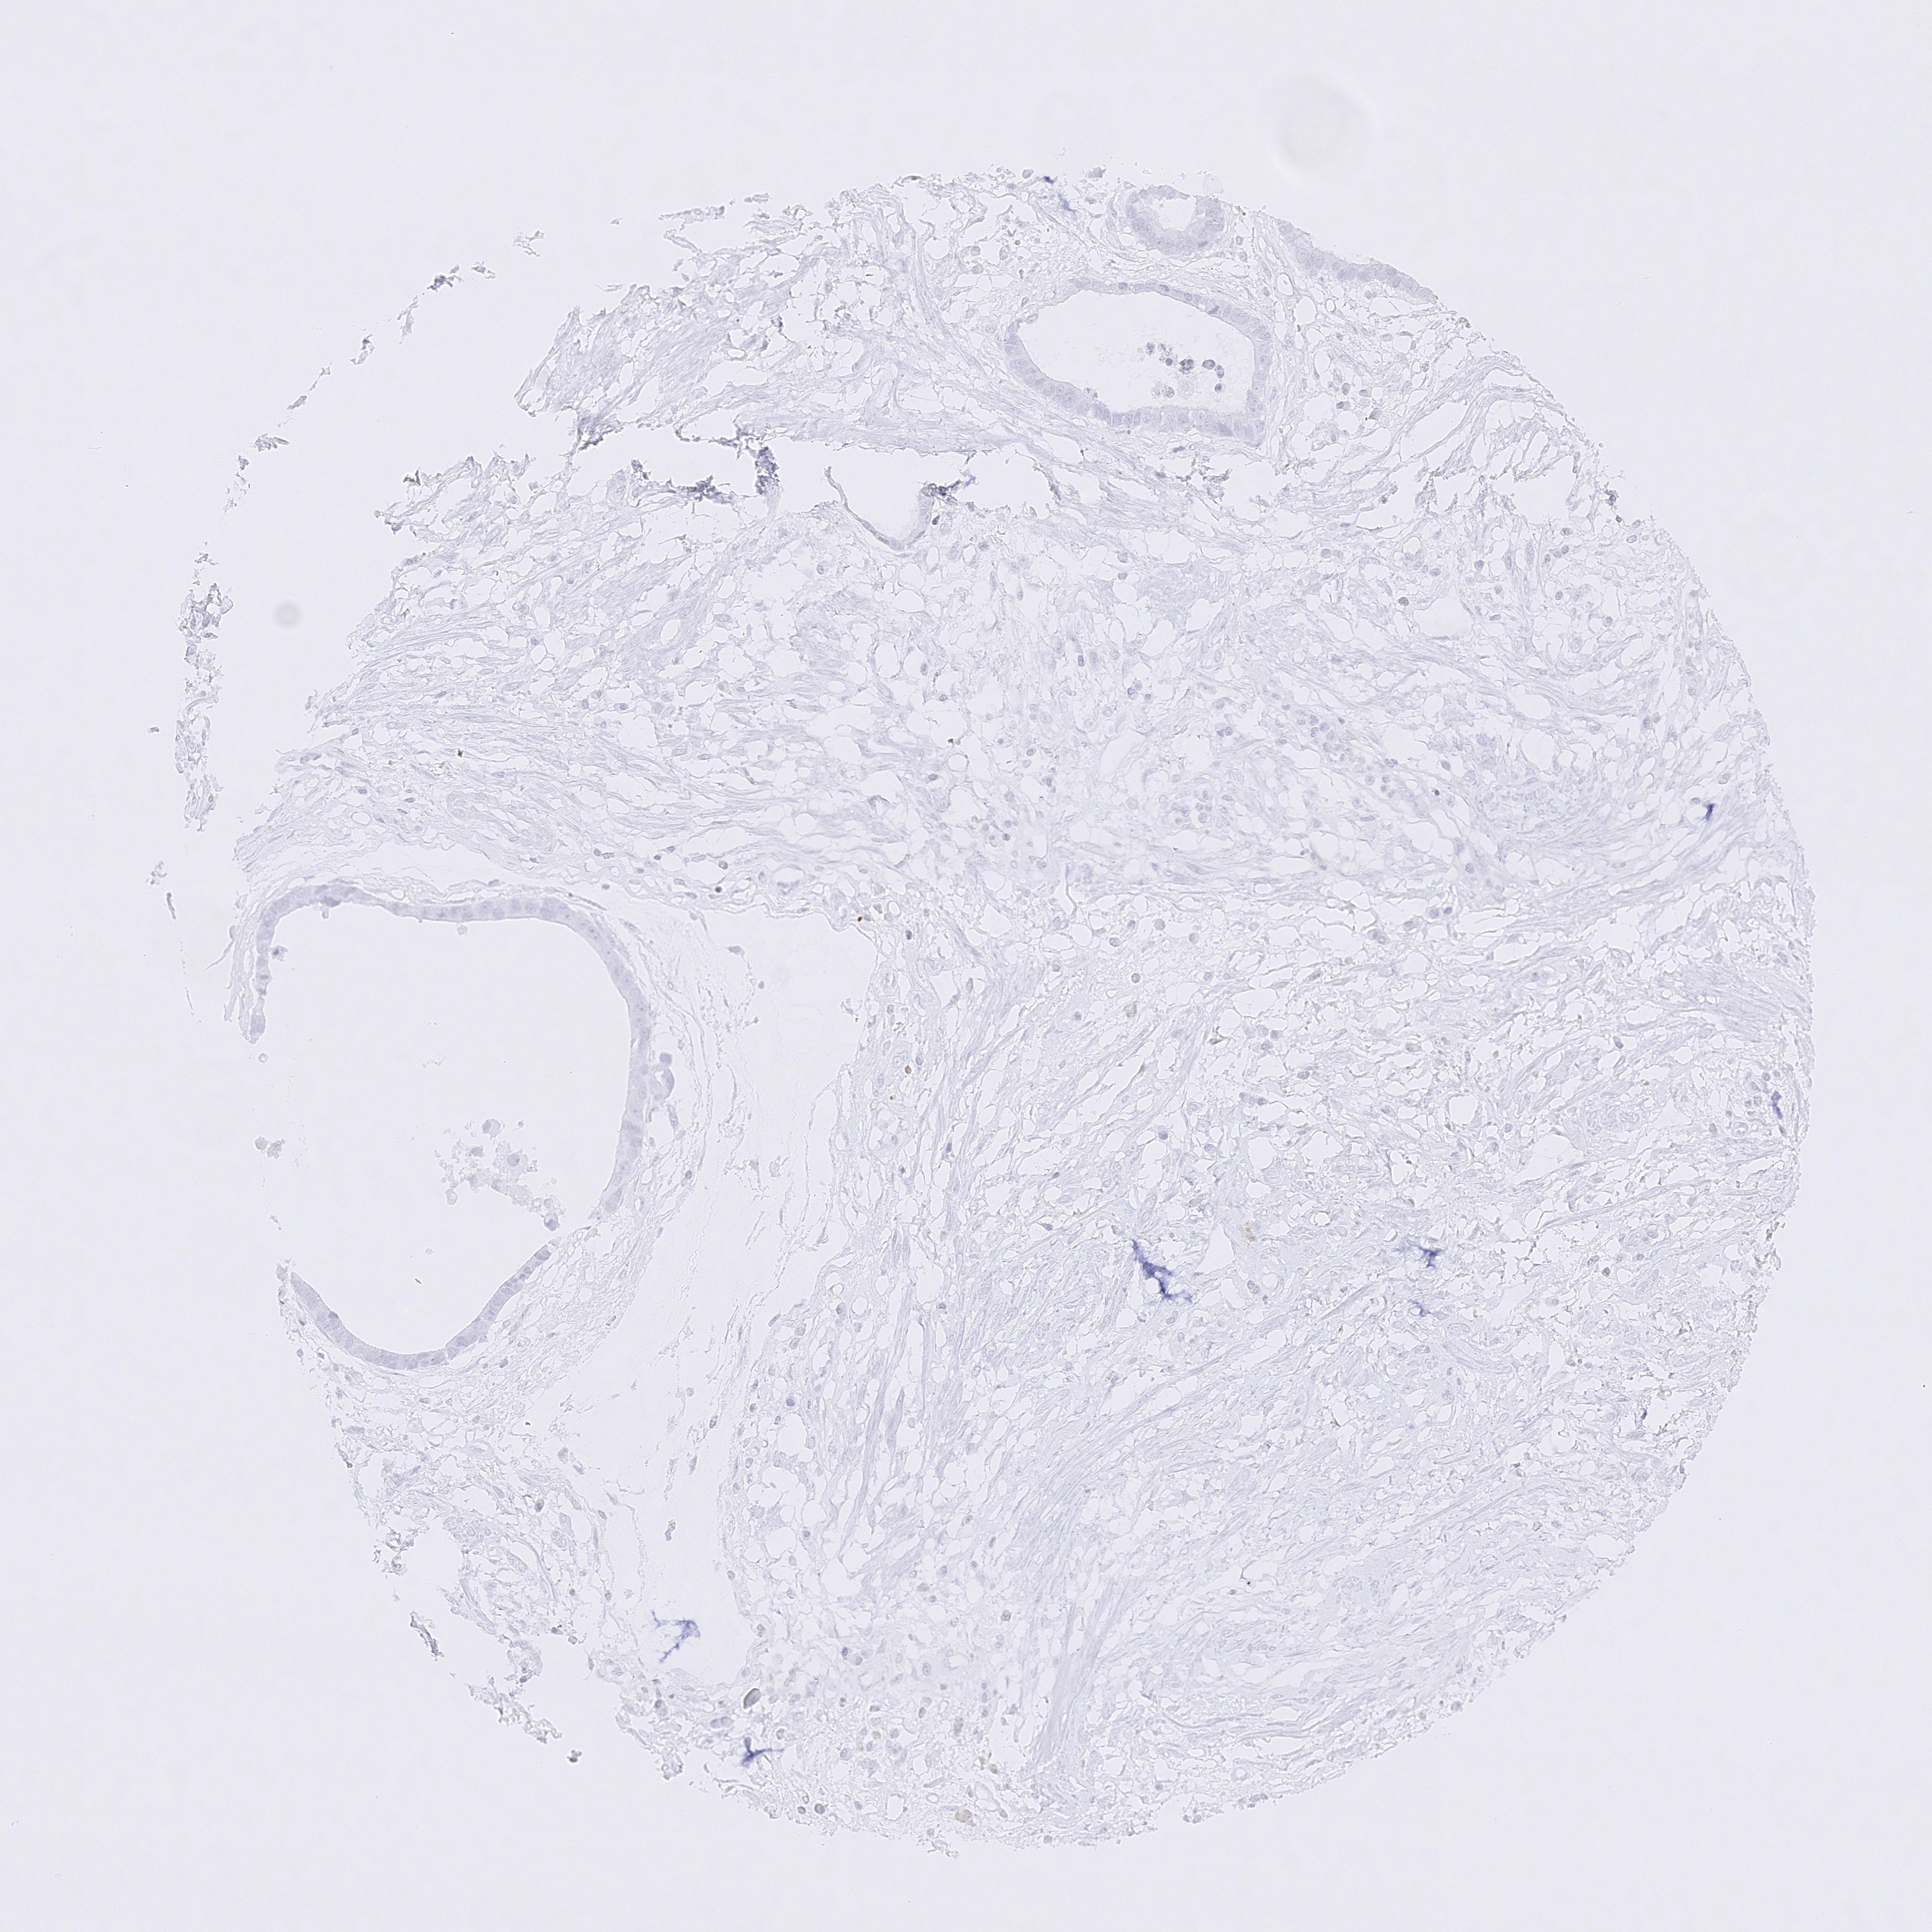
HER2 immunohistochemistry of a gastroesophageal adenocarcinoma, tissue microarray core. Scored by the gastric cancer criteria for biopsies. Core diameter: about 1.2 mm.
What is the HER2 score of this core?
IHC score: 0, negative. This score means no membrane staining, or staining in fewer than 5 tumor cells.